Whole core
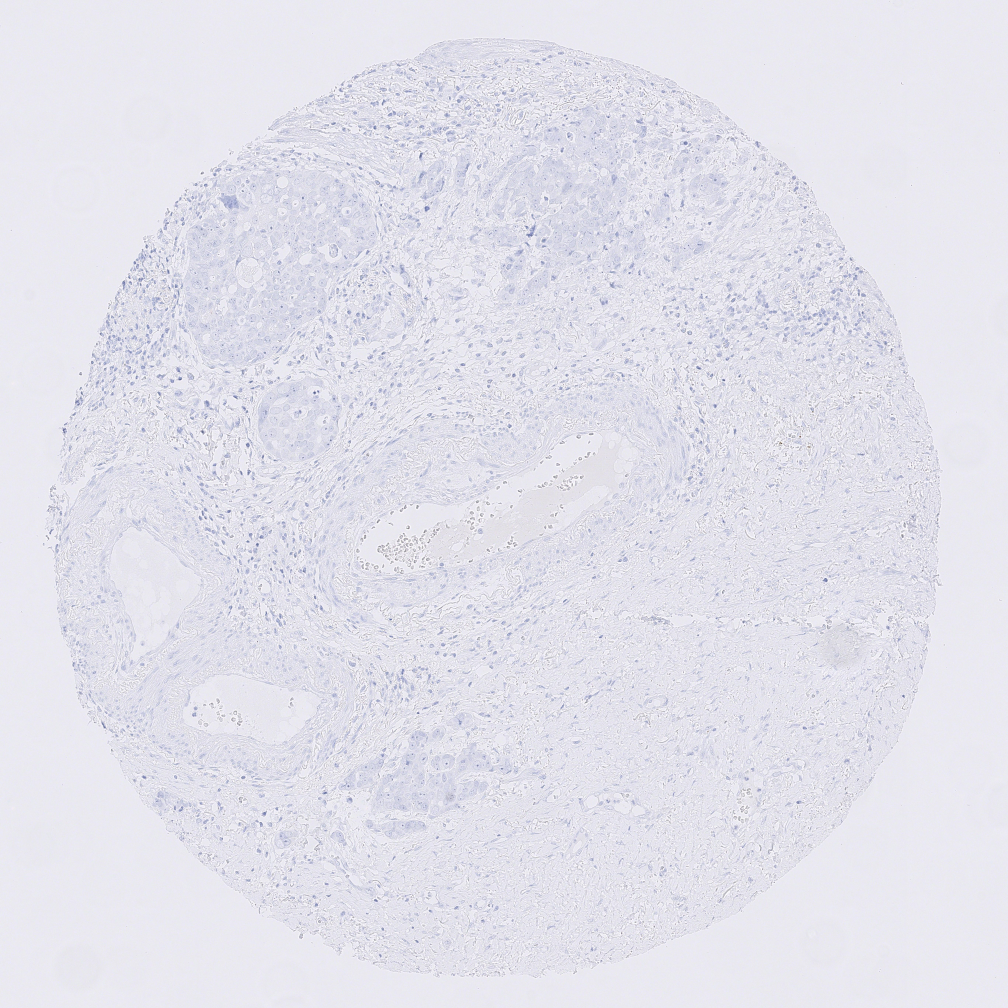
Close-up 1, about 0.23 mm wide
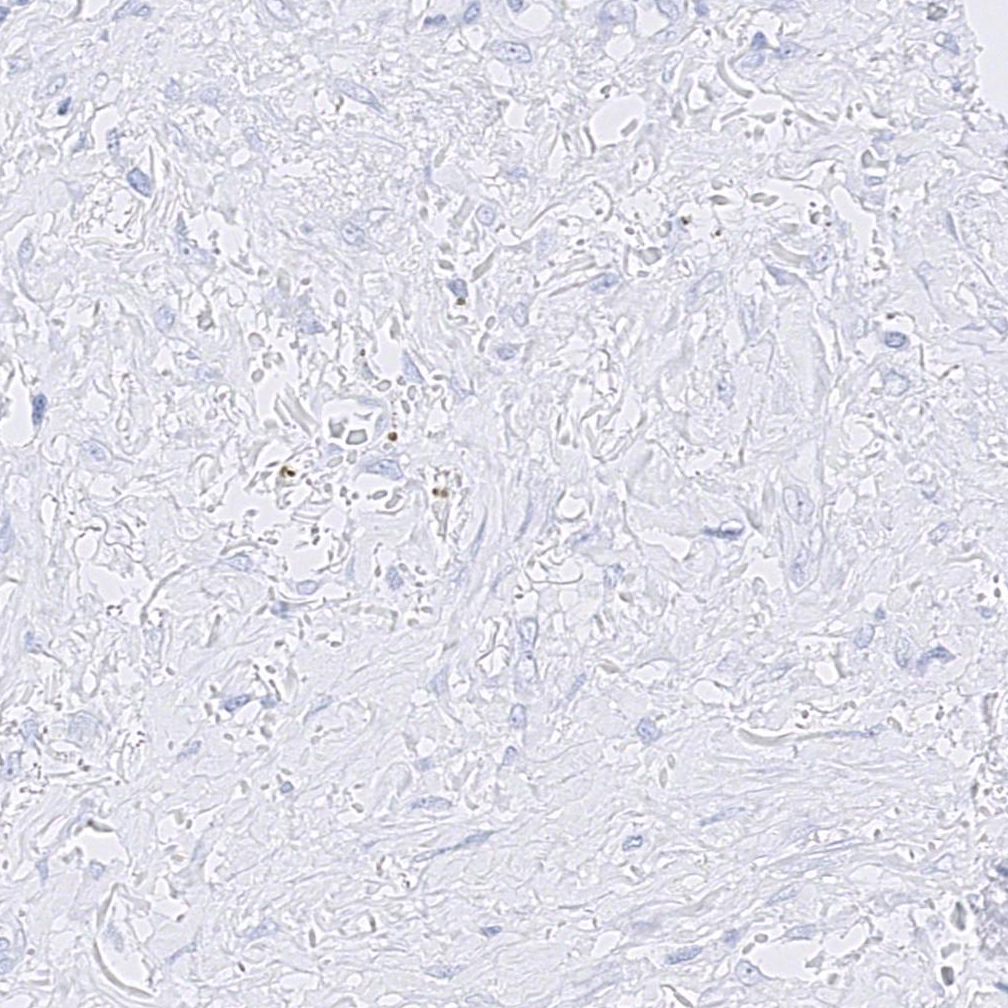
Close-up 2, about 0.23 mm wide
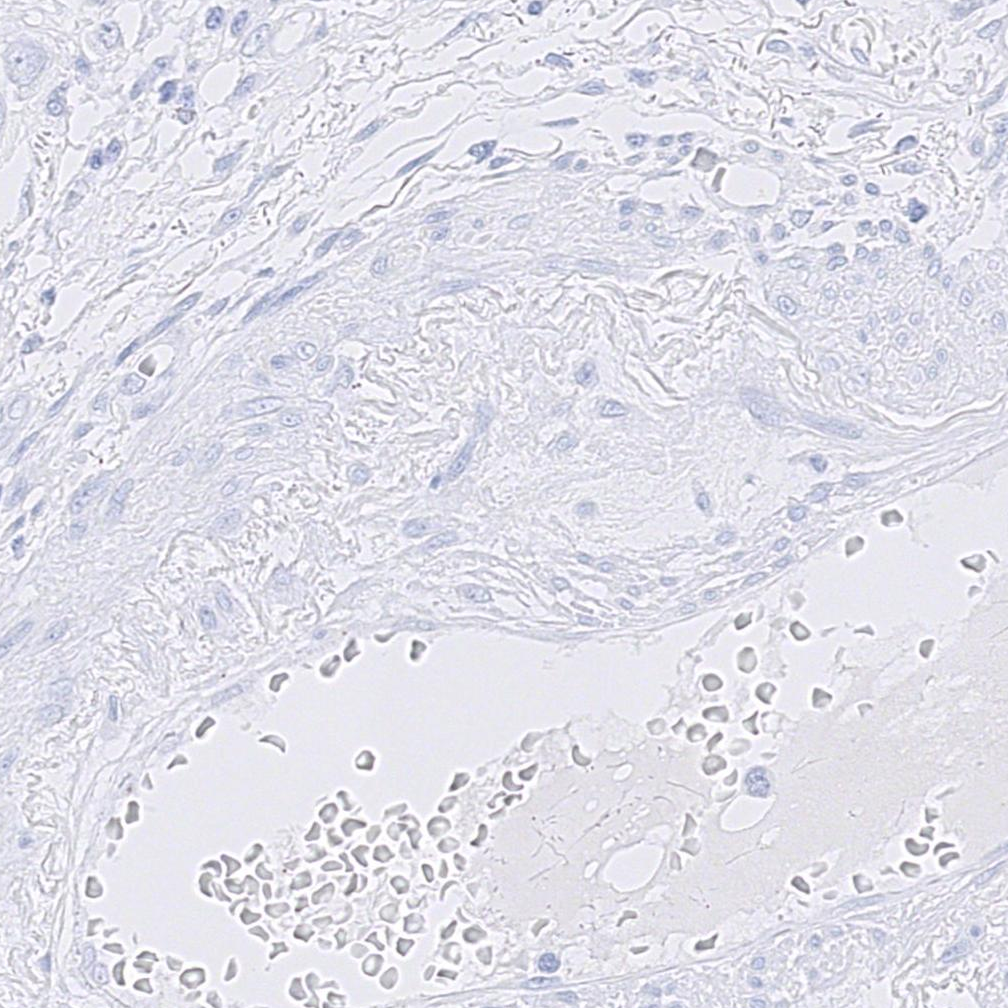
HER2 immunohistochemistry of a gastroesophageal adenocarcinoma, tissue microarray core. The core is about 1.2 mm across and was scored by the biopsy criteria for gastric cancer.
{"her2_ihc_score": "0", "interpretation": "negative"}